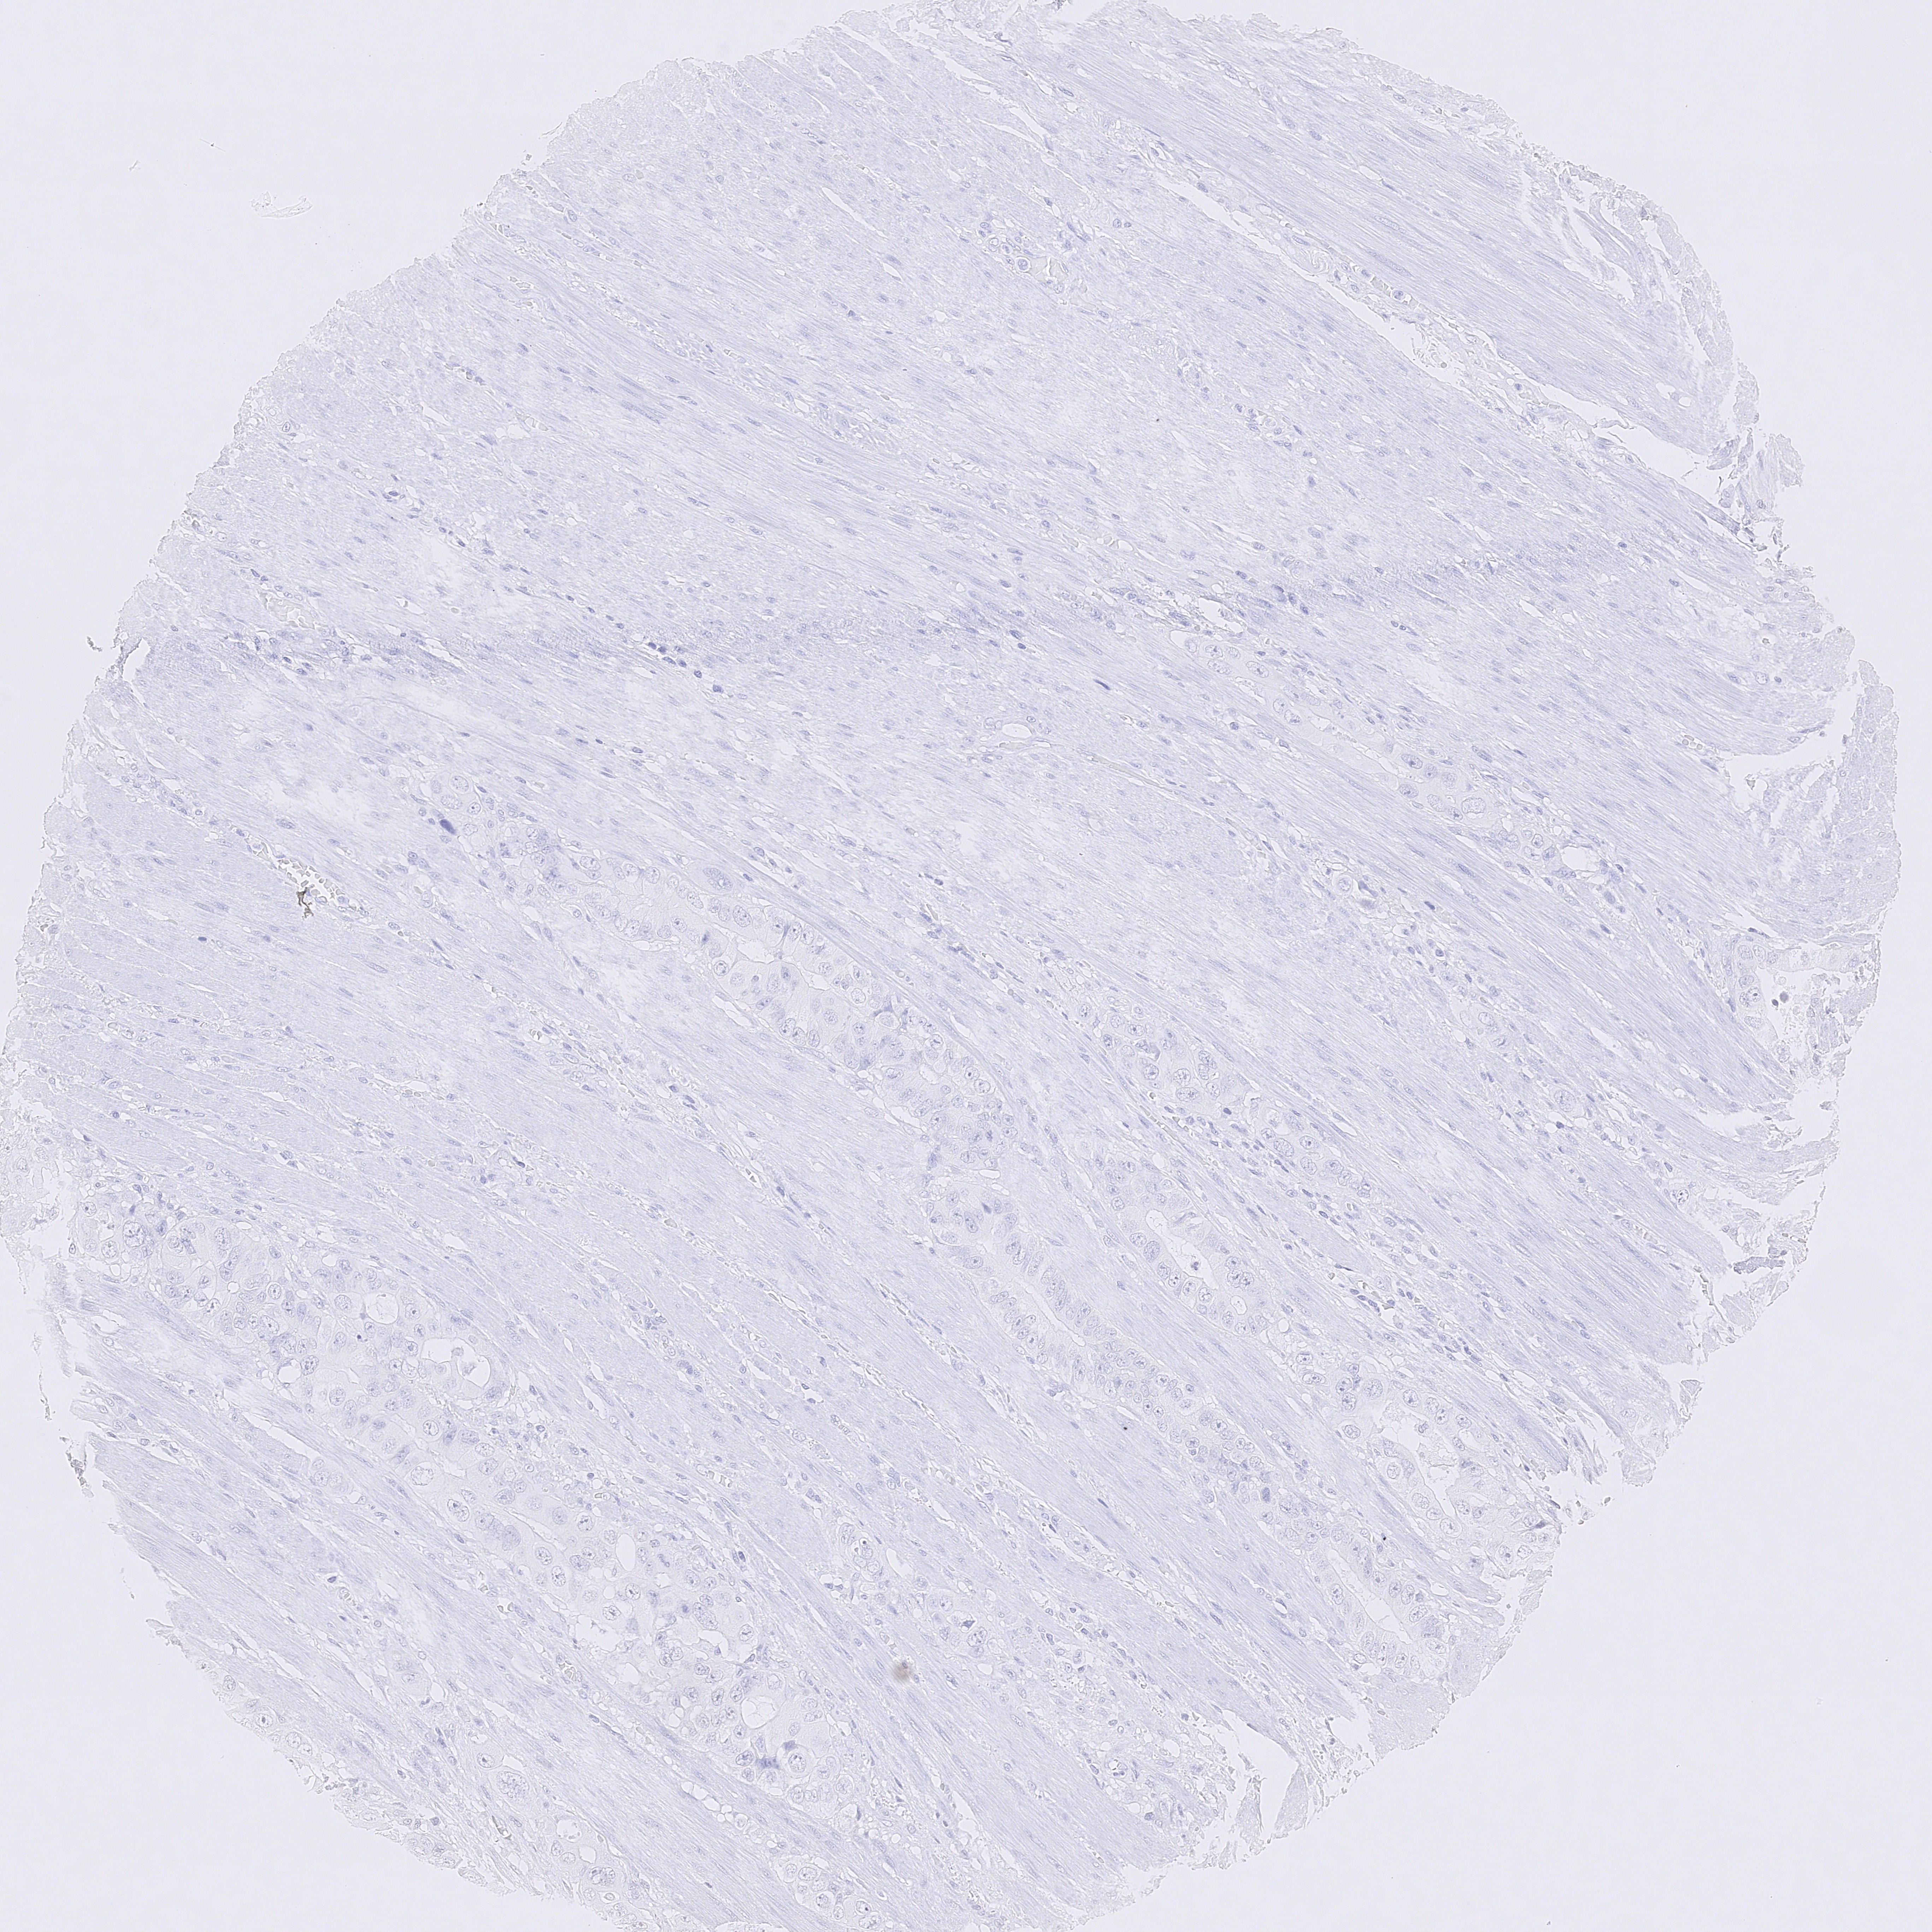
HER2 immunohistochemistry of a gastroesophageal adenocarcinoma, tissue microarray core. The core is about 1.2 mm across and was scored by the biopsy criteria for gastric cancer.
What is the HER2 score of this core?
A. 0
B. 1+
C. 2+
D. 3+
A. 0